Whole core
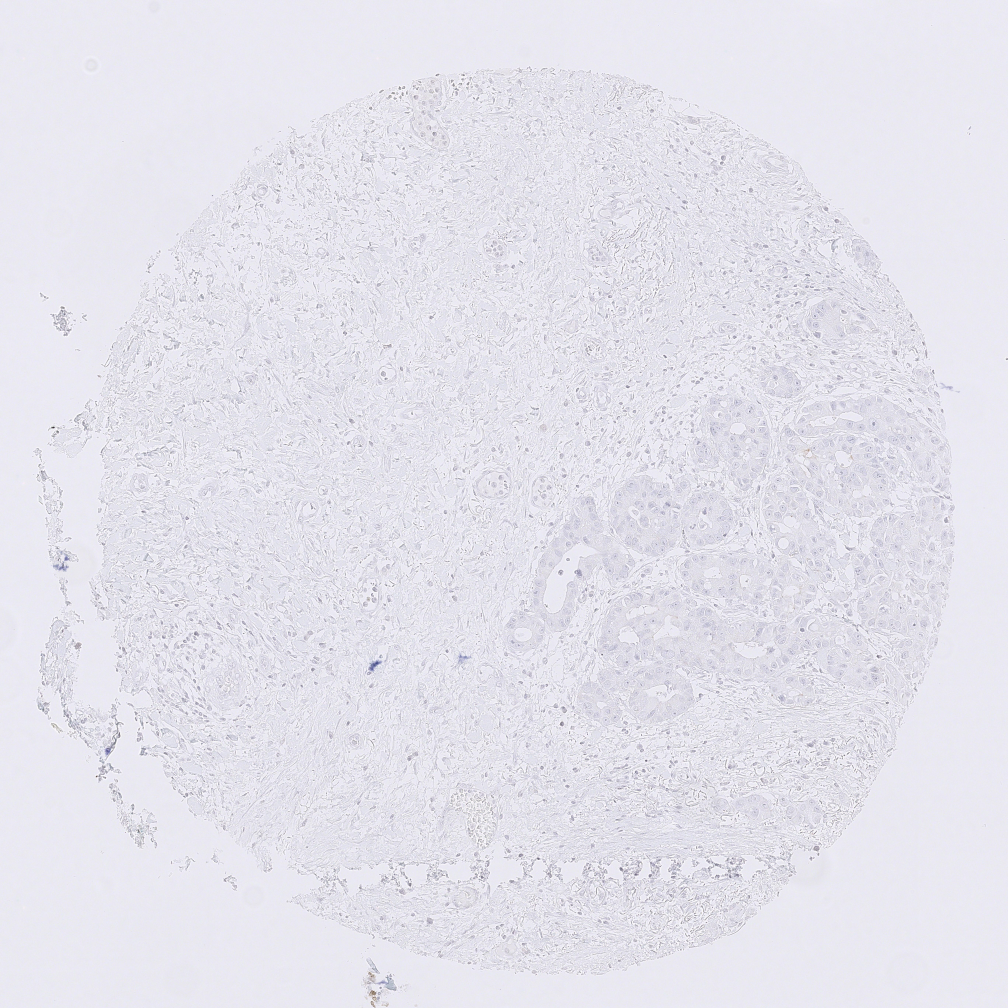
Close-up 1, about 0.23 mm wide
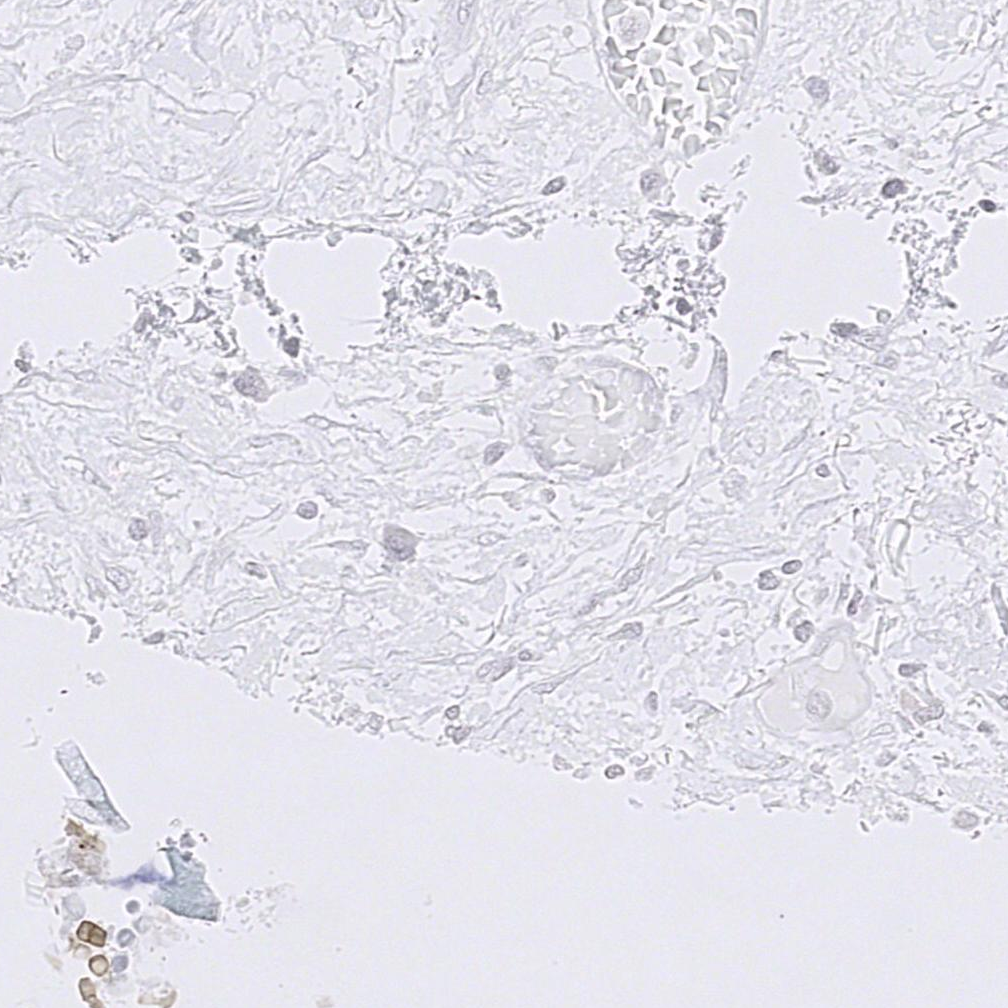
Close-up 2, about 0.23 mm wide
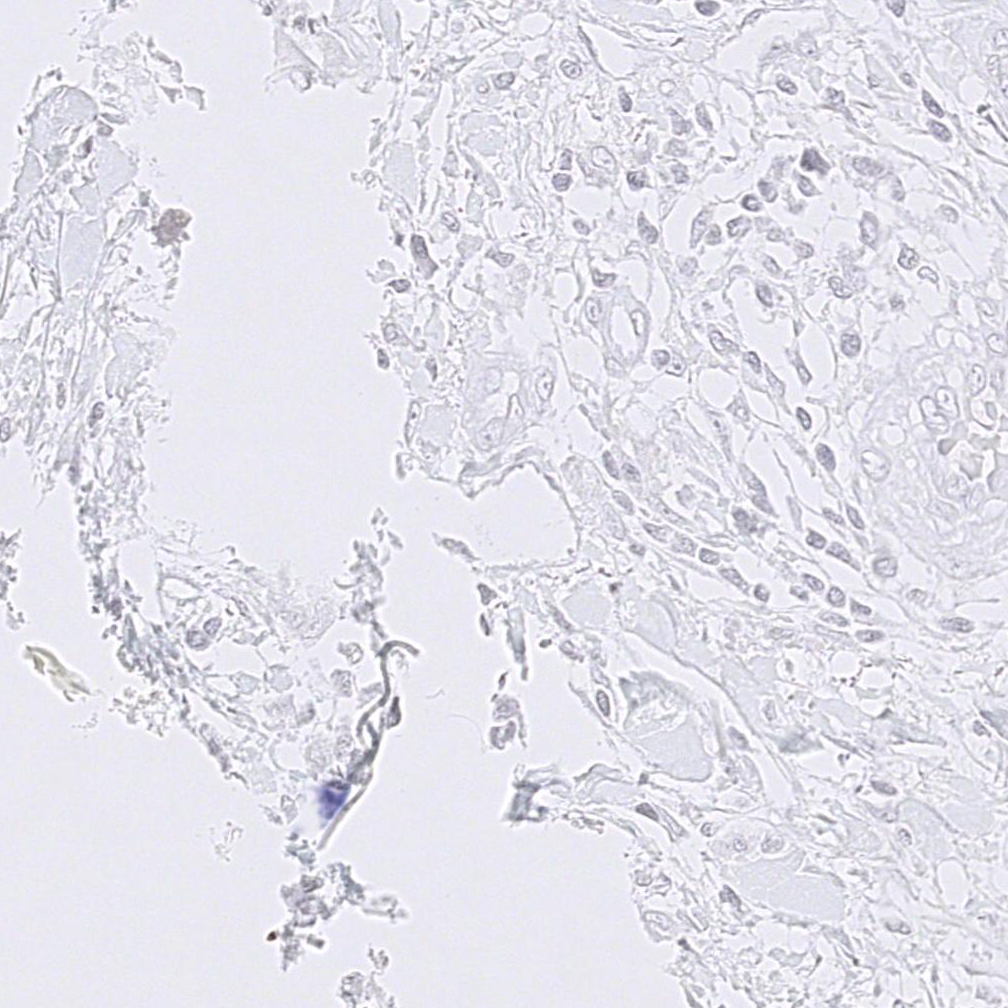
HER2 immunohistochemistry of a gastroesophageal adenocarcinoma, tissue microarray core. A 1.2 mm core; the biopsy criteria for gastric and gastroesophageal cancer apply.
Negative for HER2 by immunohistochemistry (score 0).